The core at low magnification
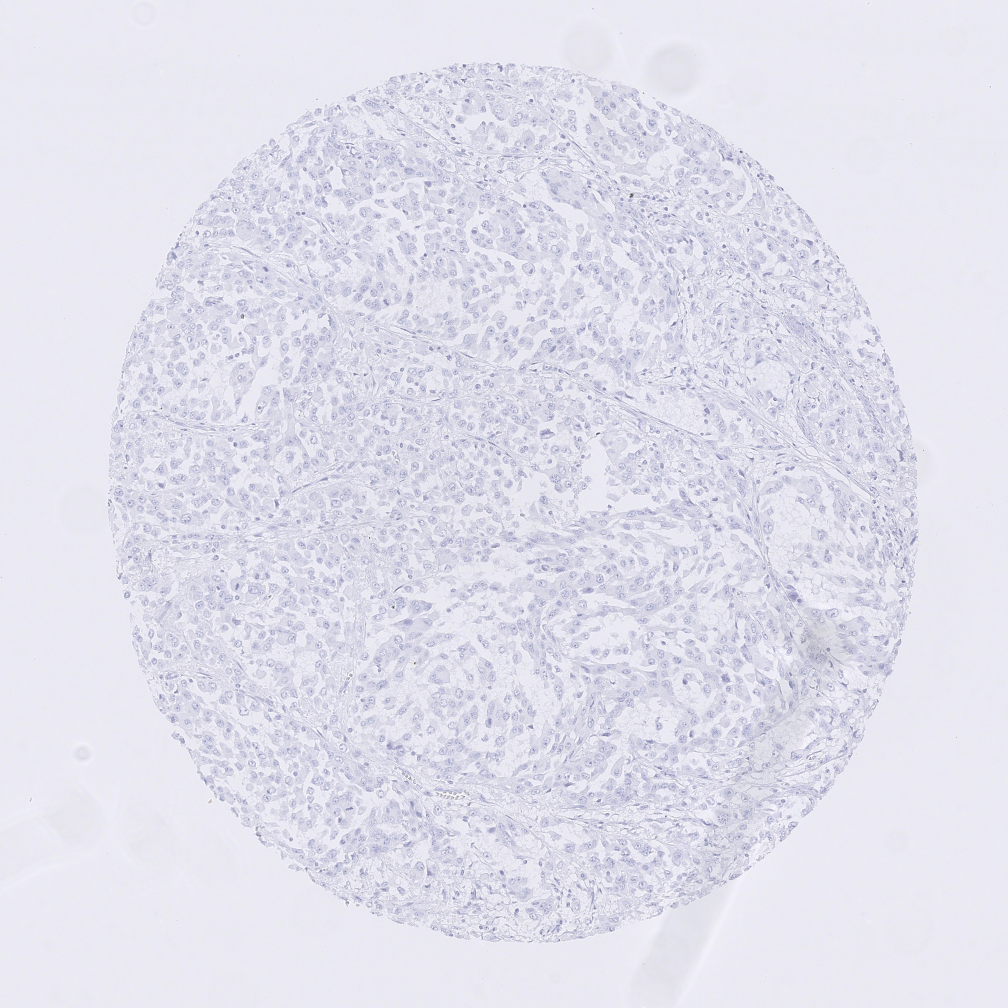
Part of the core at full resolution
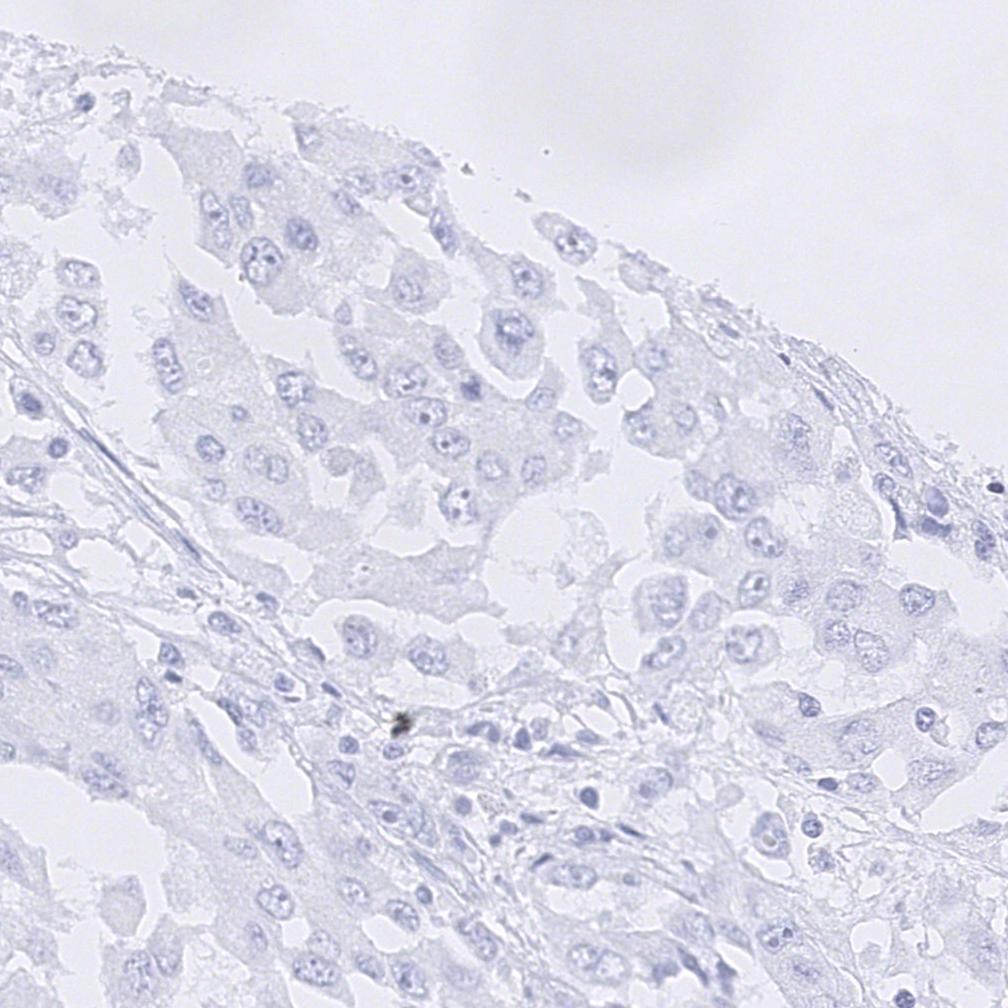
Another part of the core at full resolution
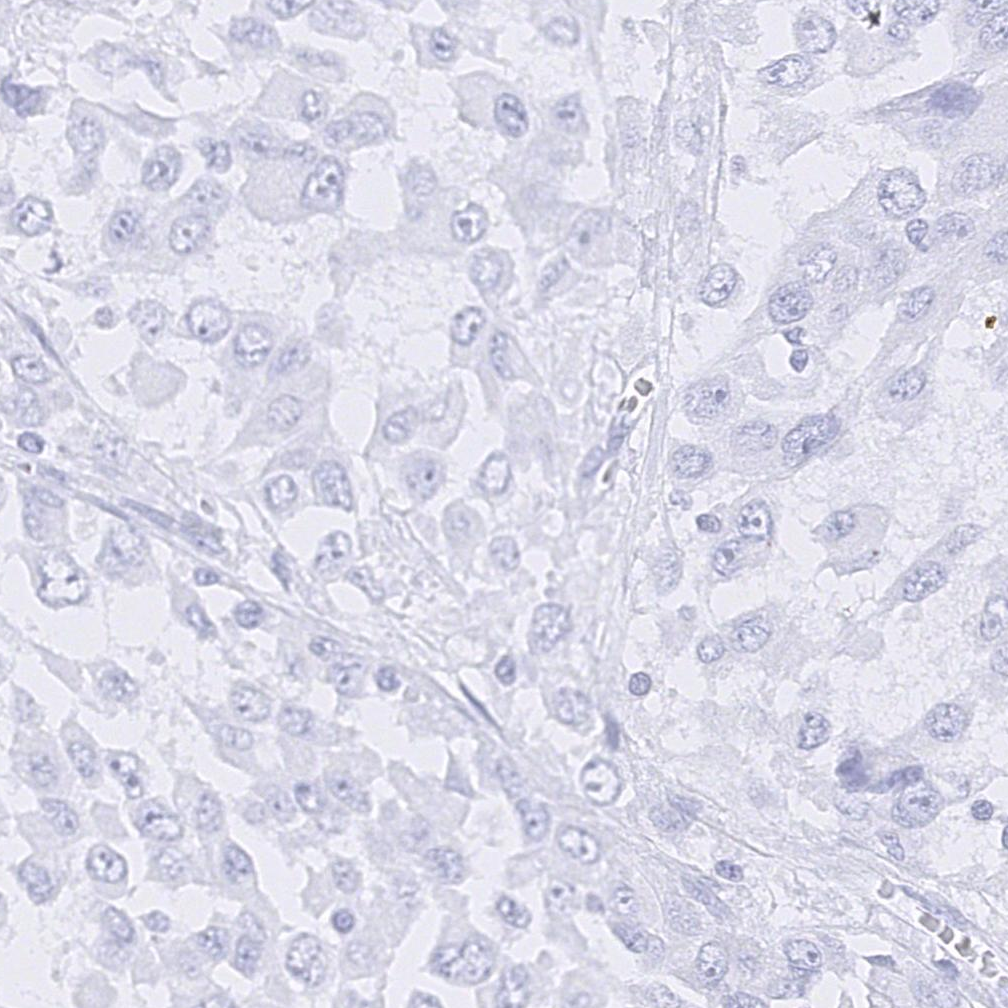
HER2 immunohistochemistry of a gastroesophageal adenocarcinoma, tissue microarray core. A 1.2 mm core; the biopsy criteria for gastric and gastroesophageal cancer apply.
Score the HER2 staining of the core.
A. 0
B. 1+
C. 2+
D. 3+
A. 0